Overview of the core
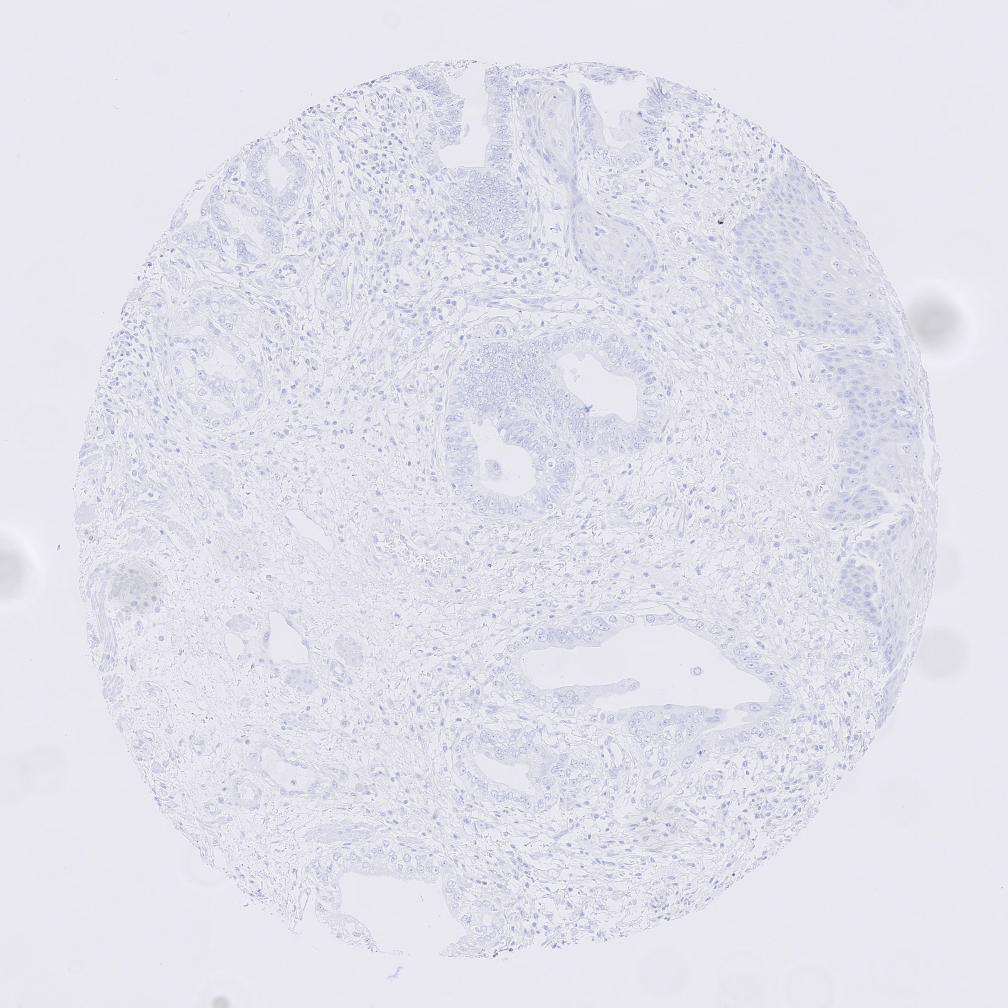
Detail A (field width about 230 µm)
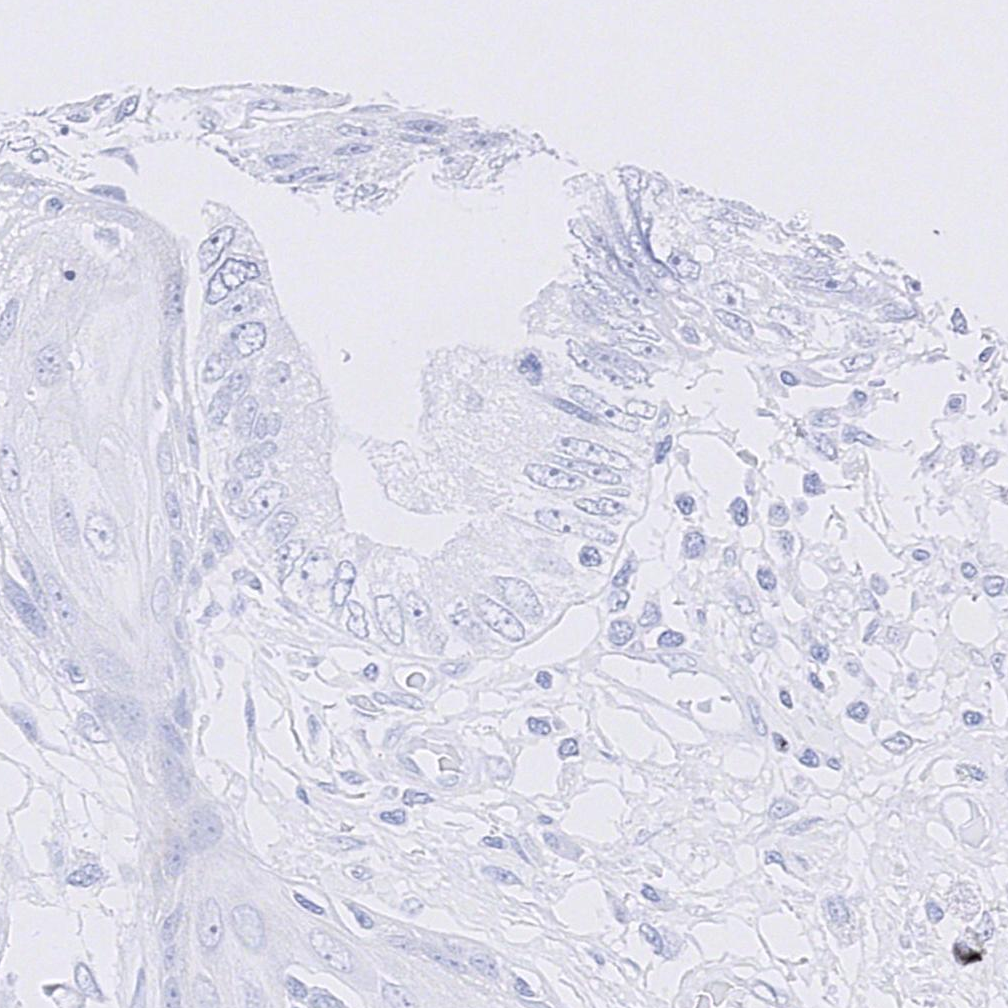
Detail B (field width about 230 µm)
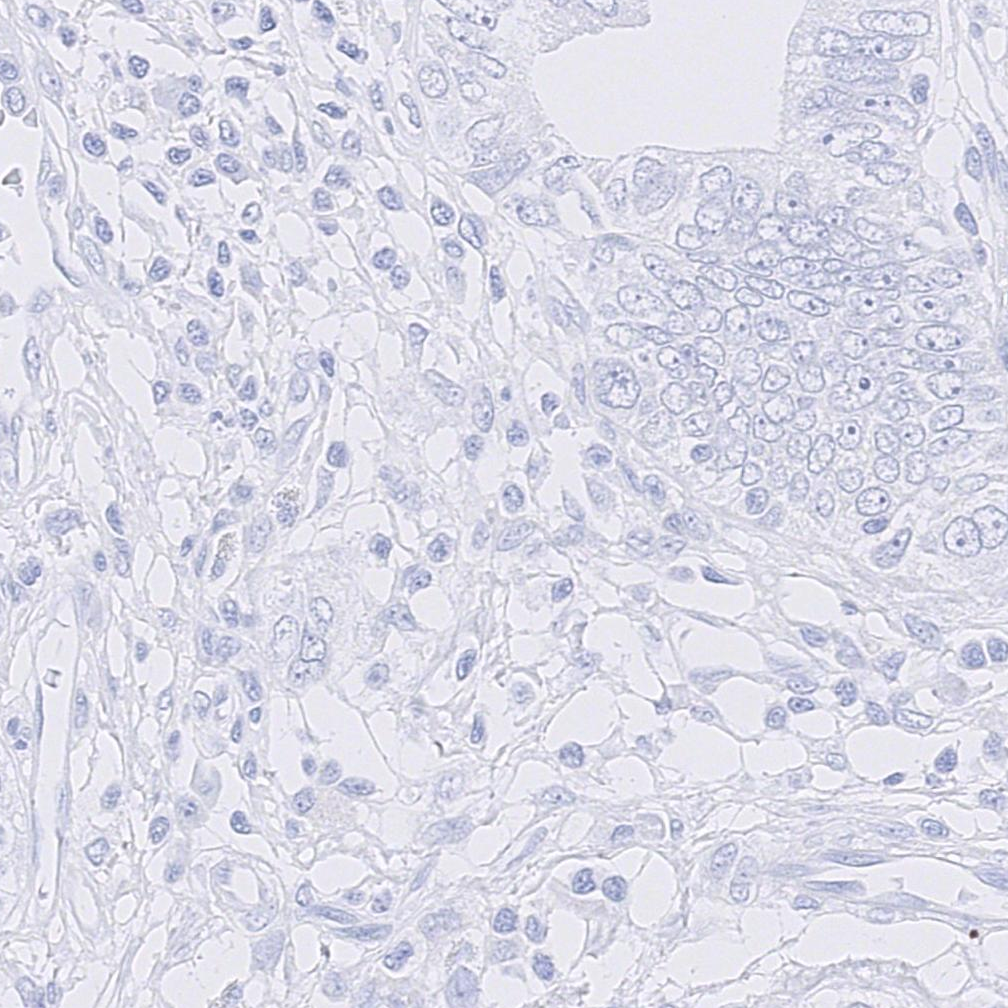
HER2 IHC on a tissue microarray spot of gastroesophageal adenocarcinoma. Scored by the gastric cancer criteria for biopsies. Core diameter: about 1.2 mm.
HER2 IHC score: 0
Interpretation: negative